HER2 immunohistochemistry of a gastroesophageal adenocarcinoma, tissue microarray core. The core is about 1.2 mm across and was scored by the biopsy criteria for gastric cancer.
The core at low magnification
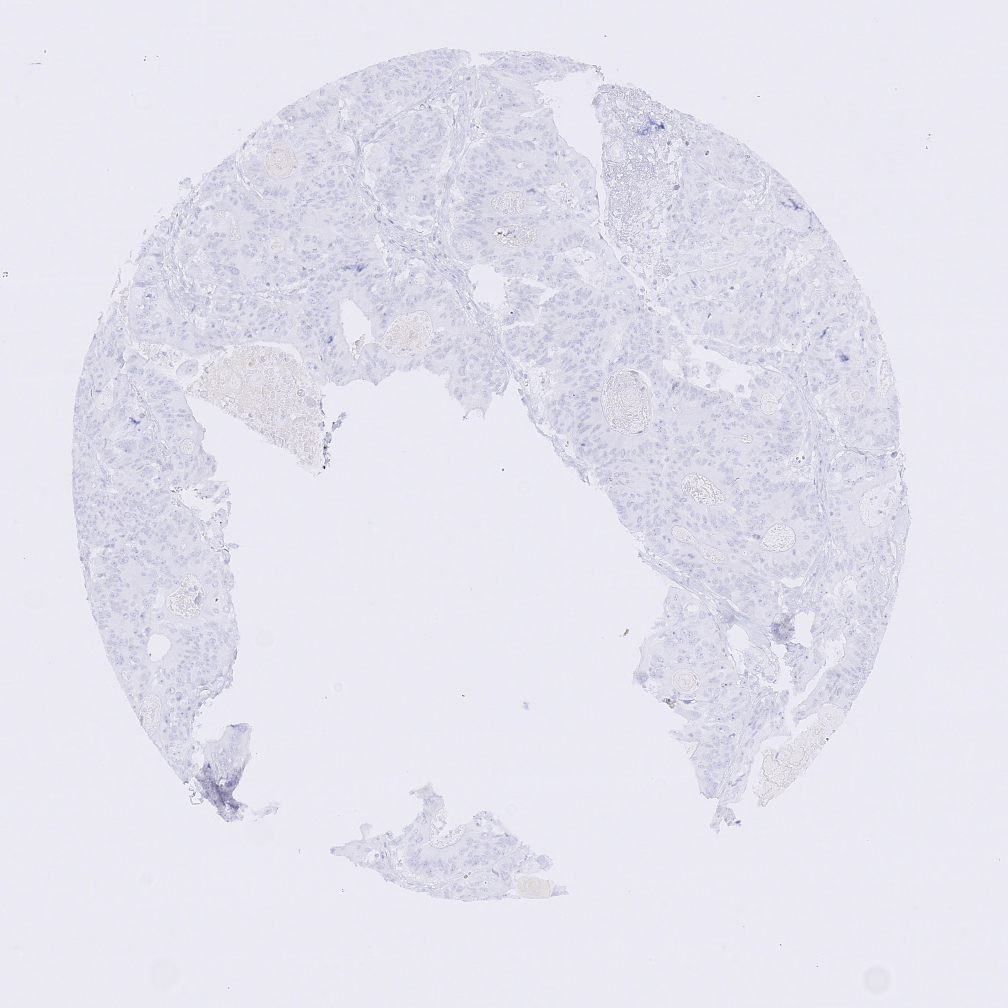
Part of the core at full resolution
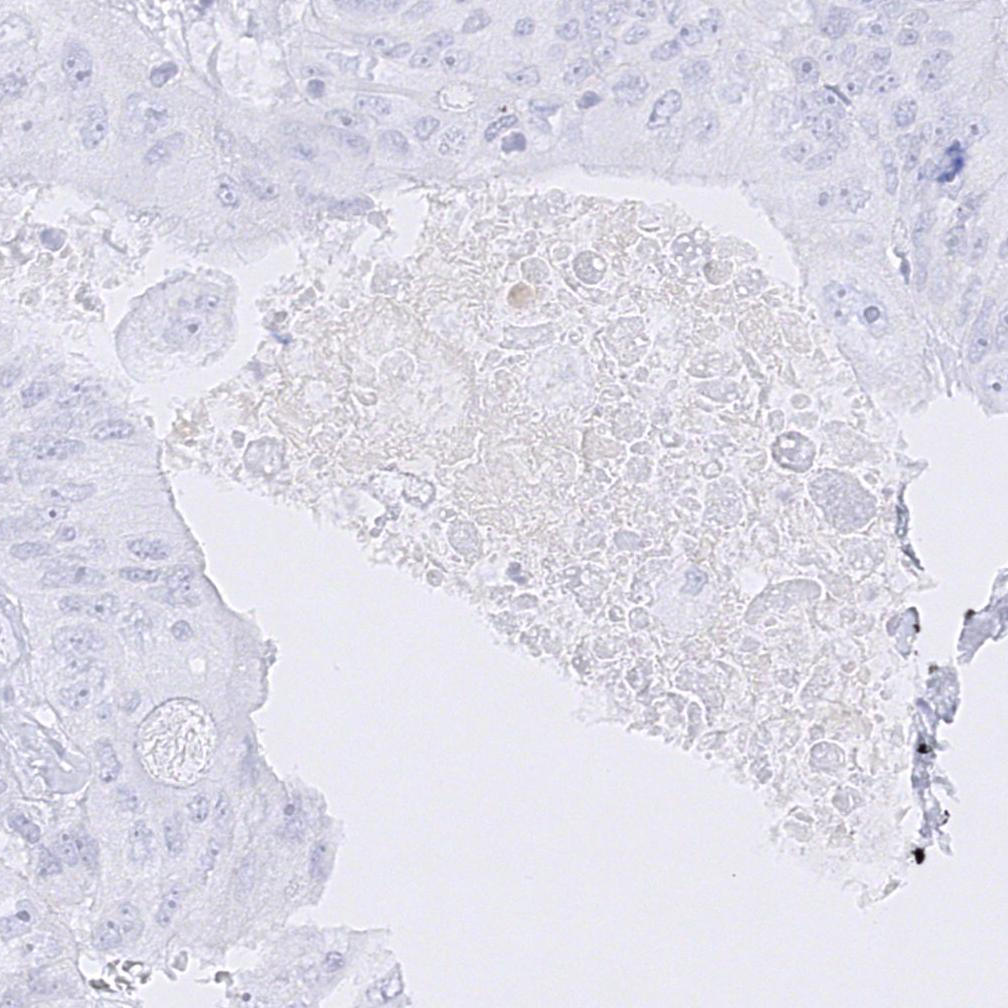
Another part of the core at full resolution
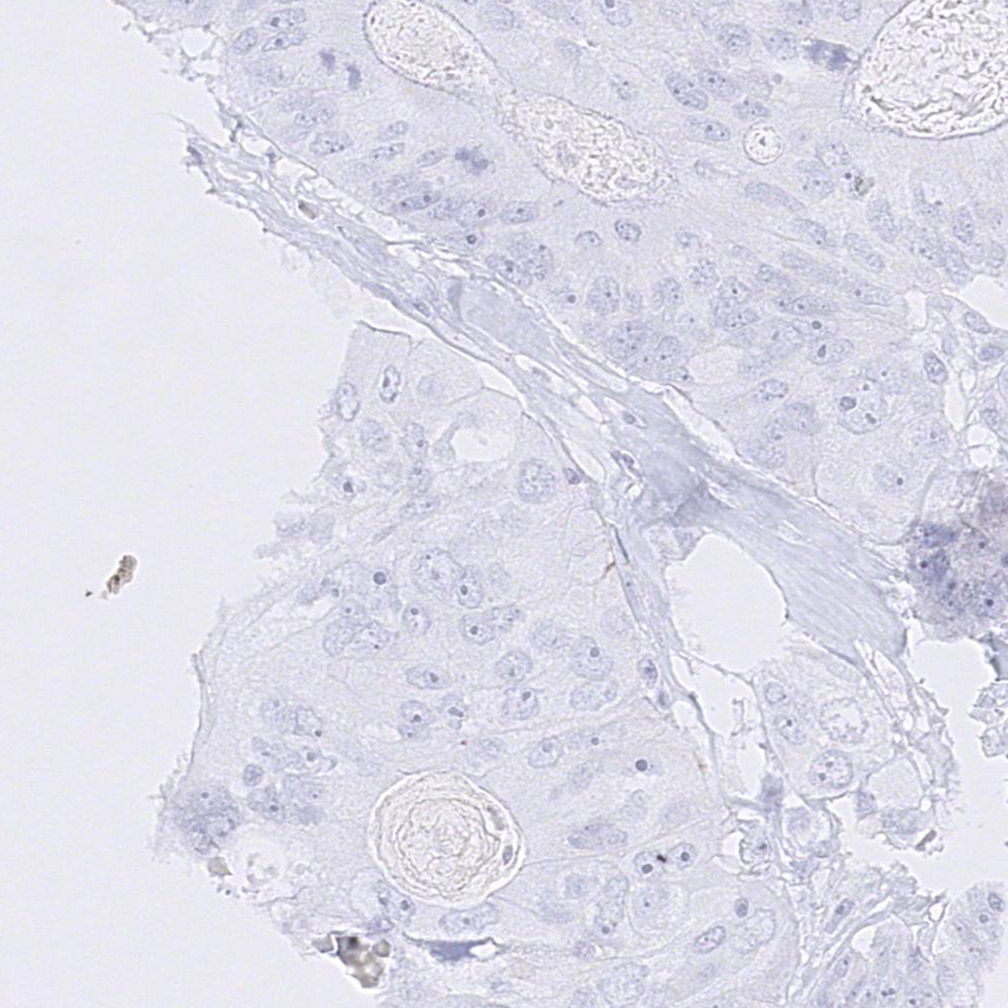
IHC score: 0
Interpretation: negative